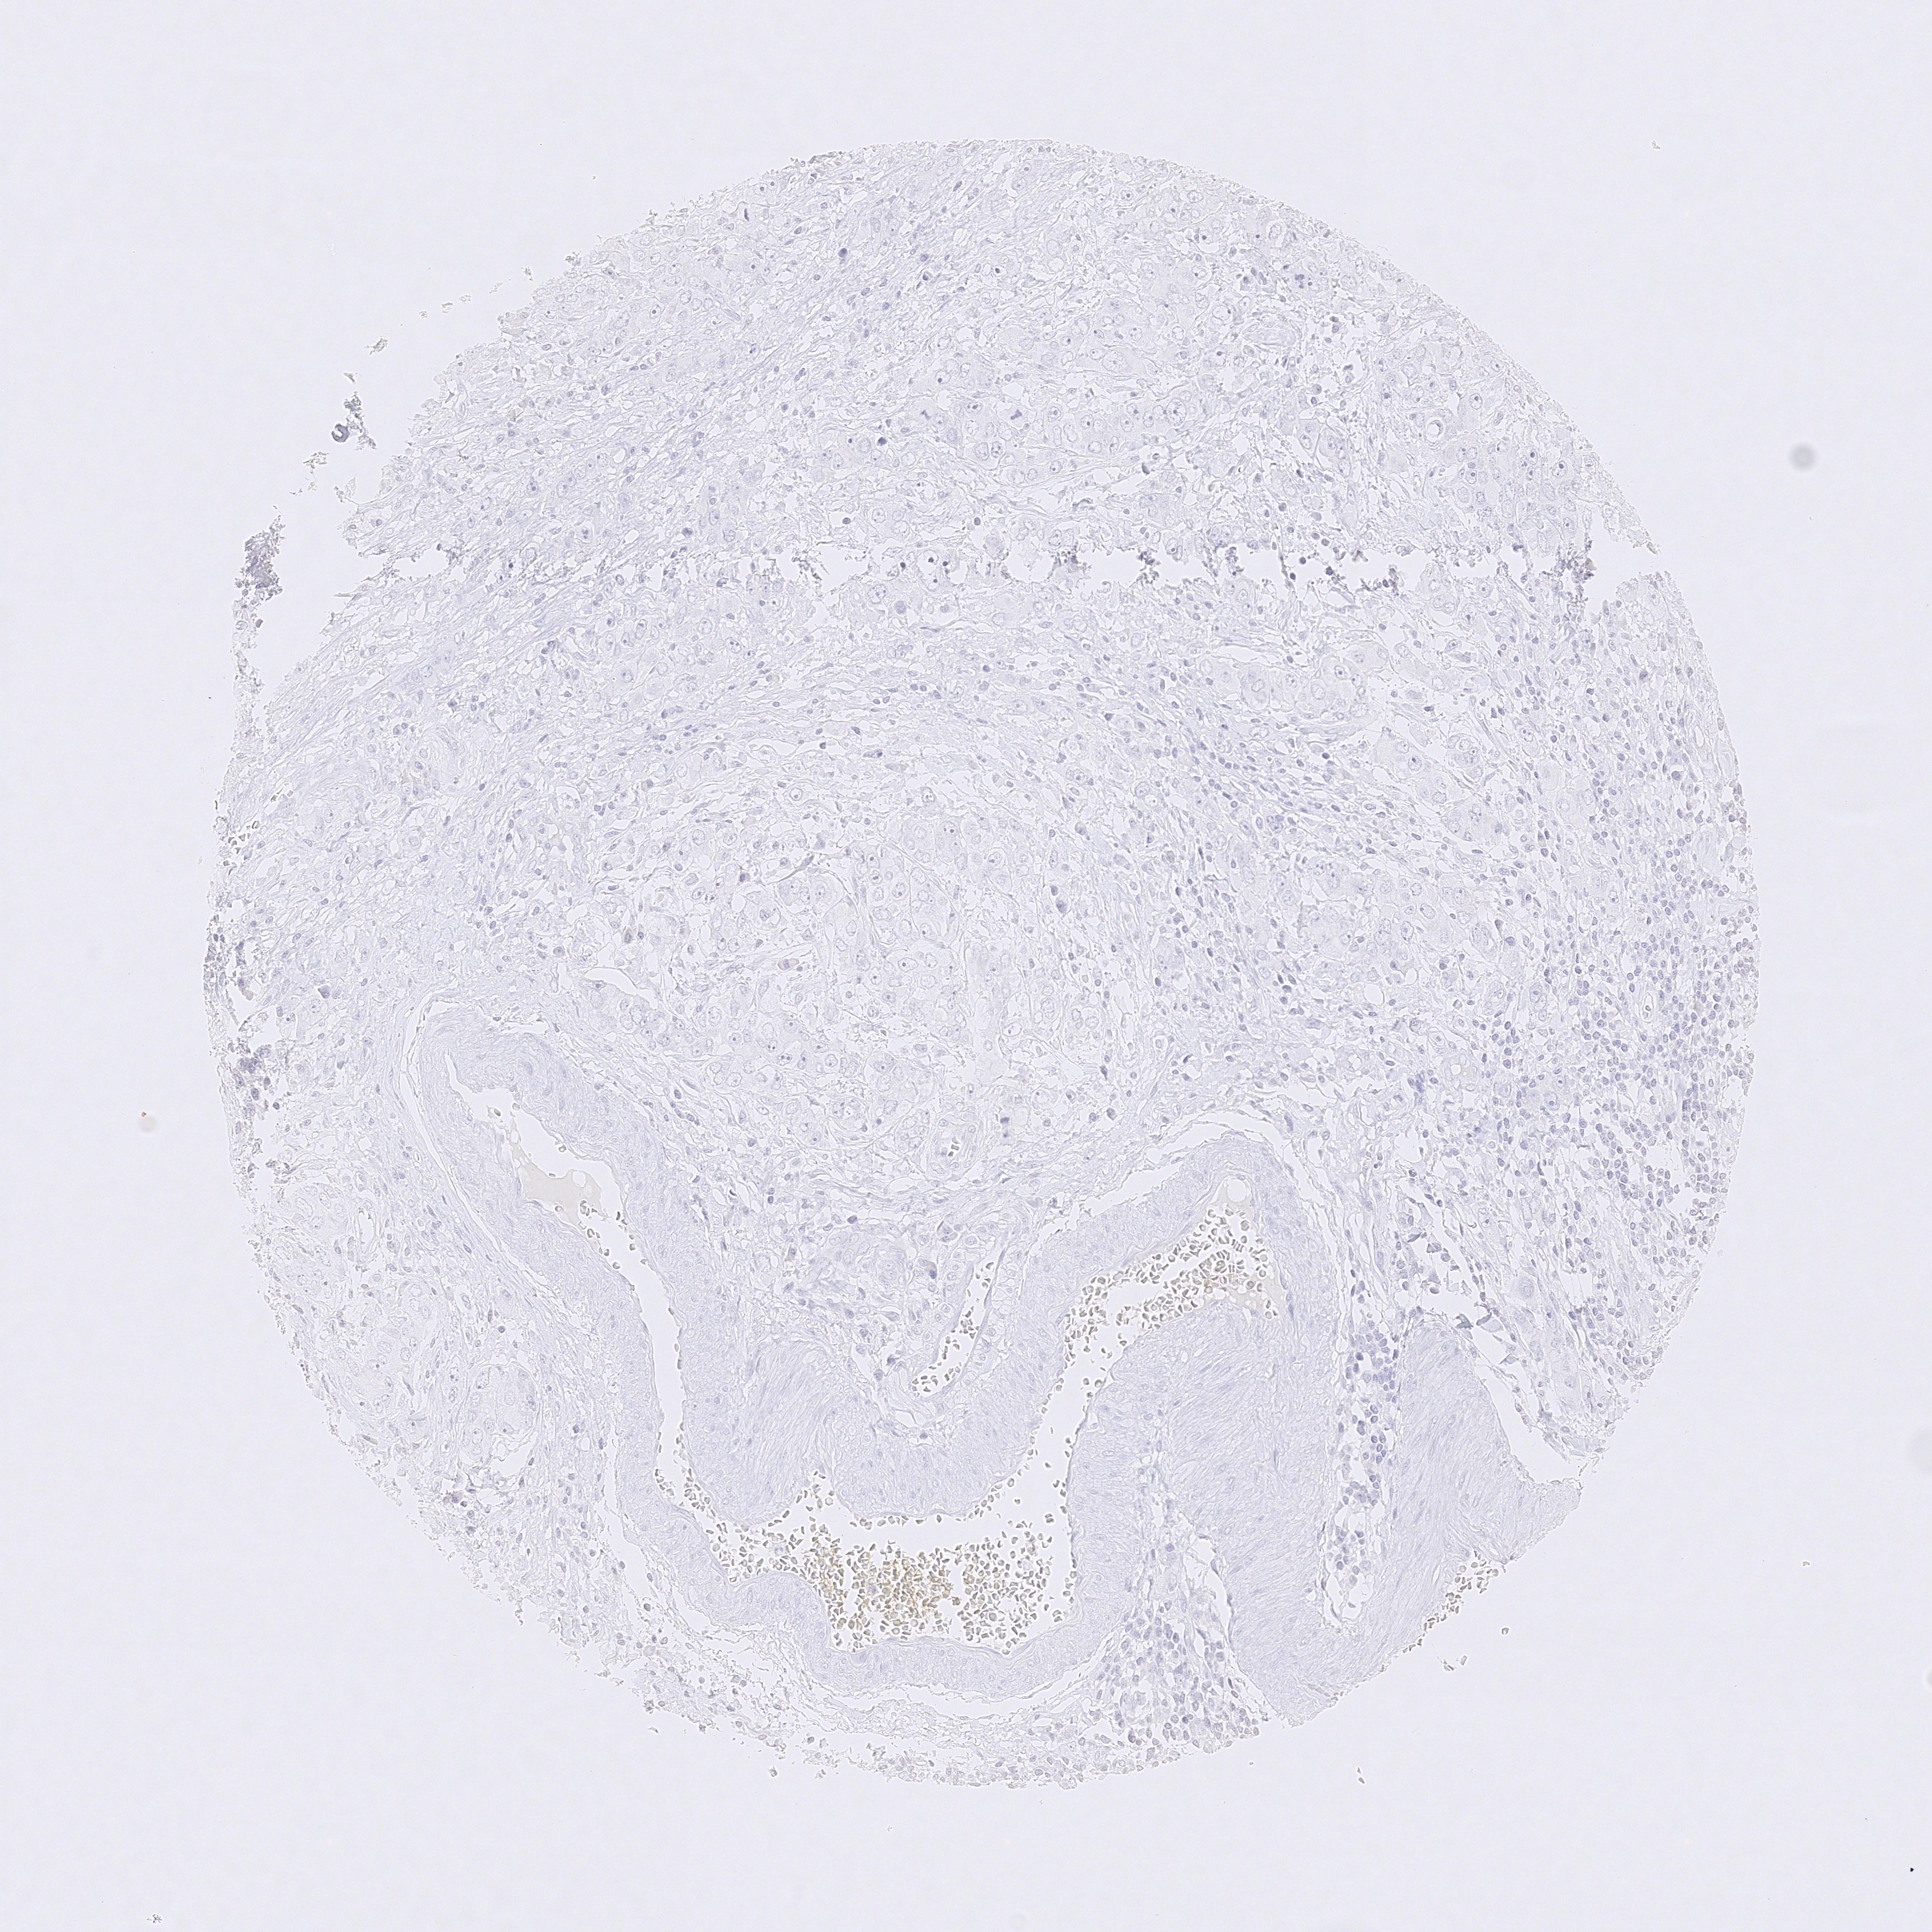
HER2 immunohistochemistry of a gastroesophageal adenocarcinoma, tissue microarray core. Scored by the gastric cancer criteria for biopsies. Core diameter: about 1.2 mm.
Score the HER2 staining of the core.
IHC score: 0, negative. This score means no group of 5 or more tumor cells with membrane staining.